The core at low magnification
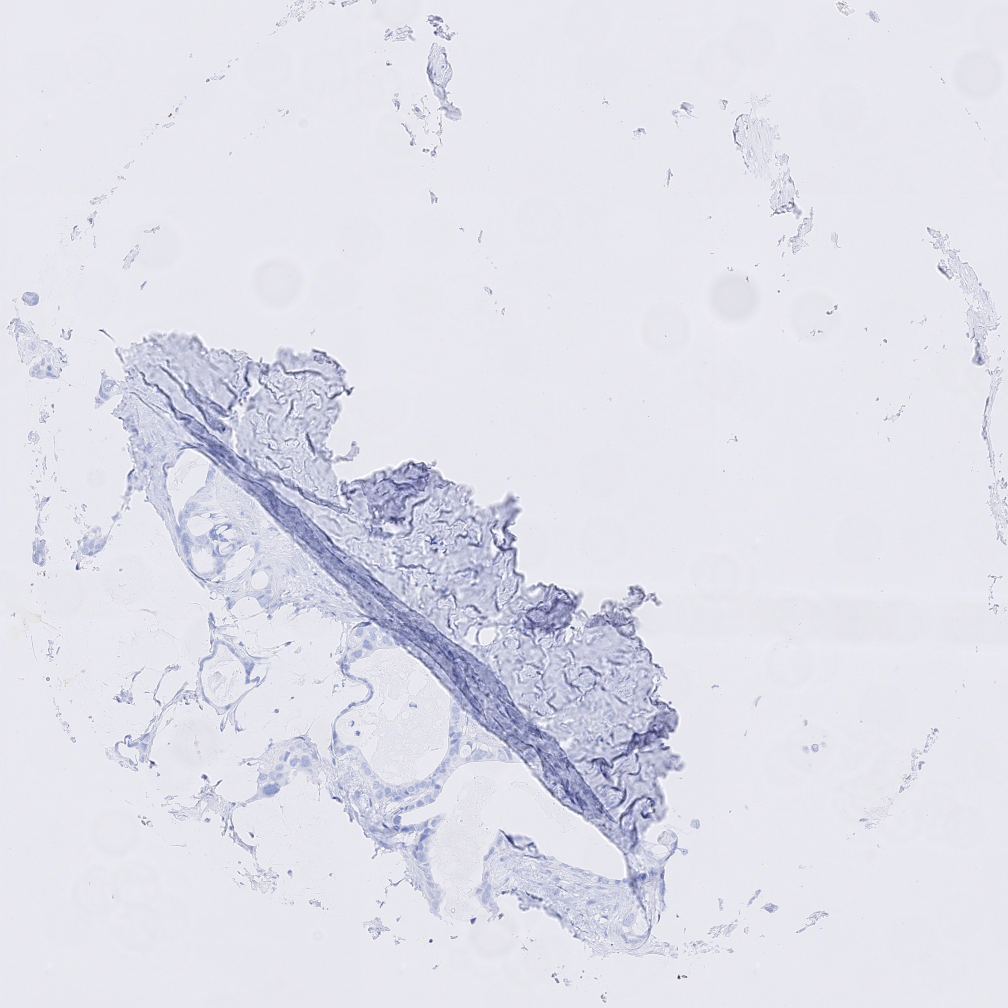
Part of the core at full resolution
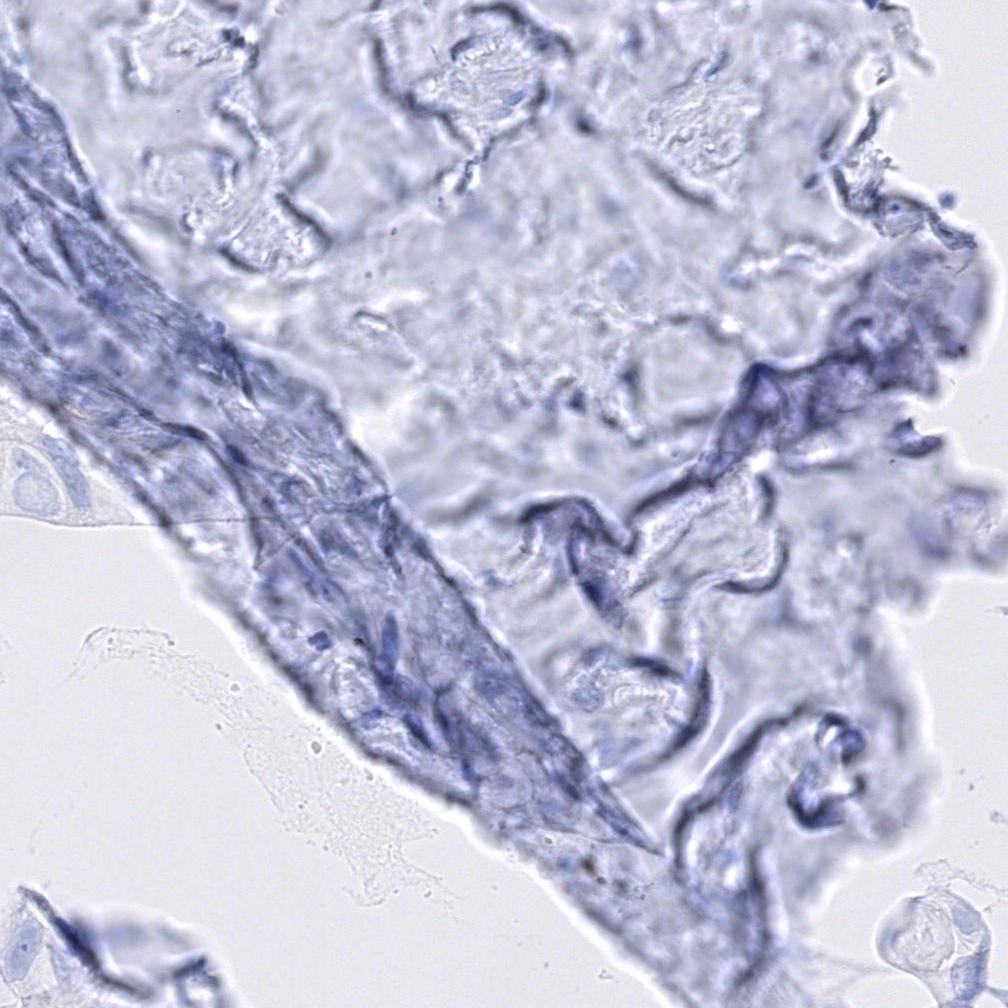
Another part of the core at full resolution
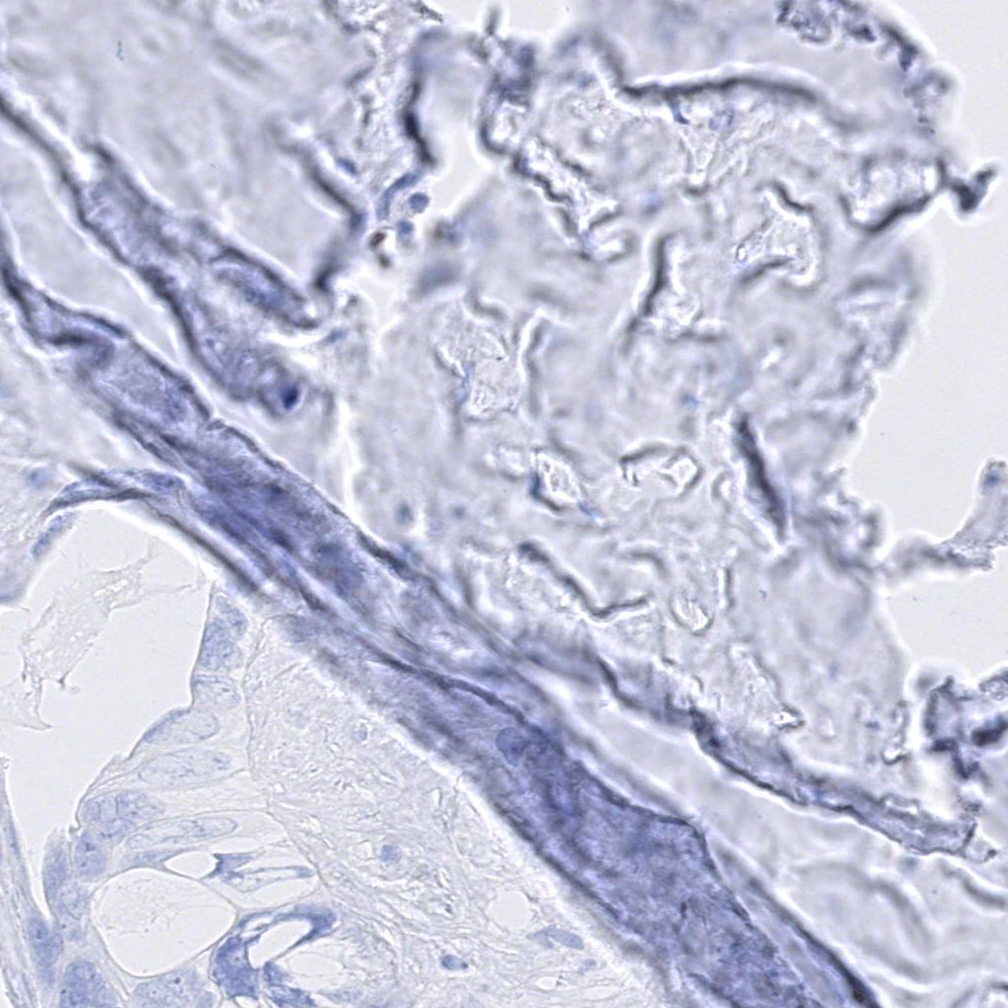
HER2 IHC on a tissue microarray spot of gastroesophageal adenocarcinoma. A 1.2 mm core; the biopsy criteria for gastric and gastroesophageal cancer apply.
The core is HER2-negative.